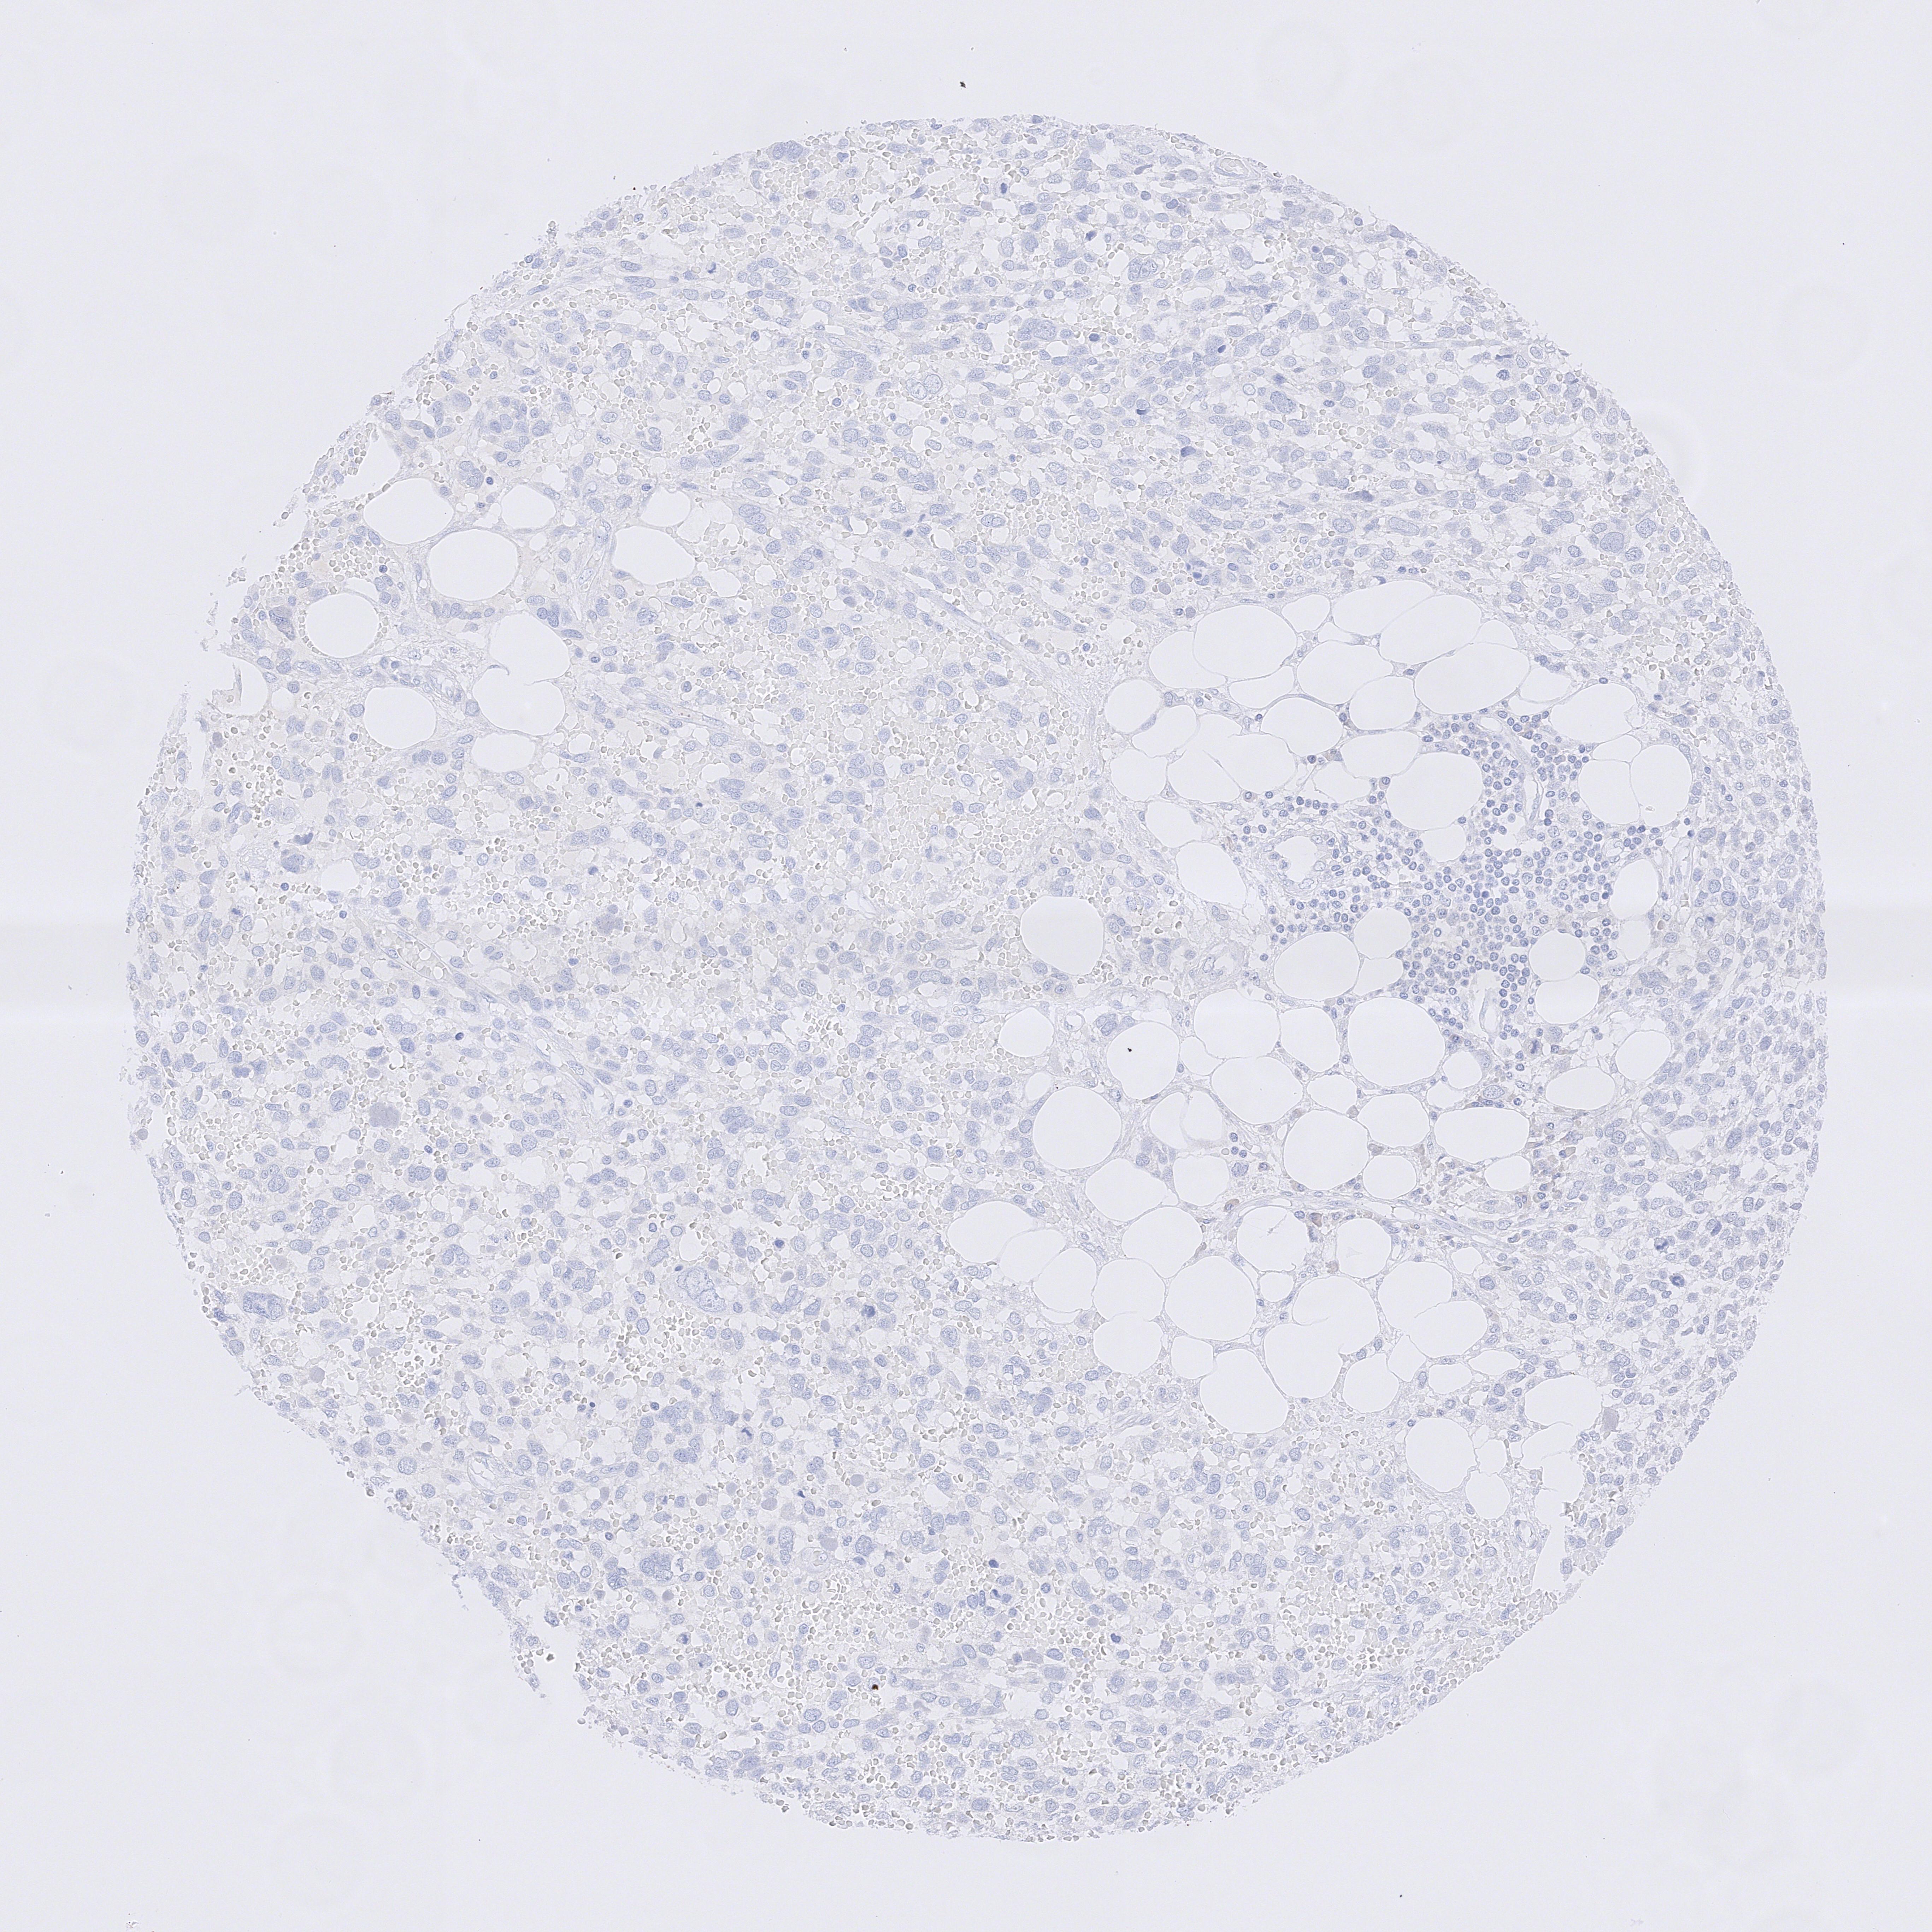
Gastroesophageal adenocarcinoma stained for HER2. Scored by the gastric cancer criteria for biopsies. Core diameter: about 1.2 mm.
HER2 status: negative.